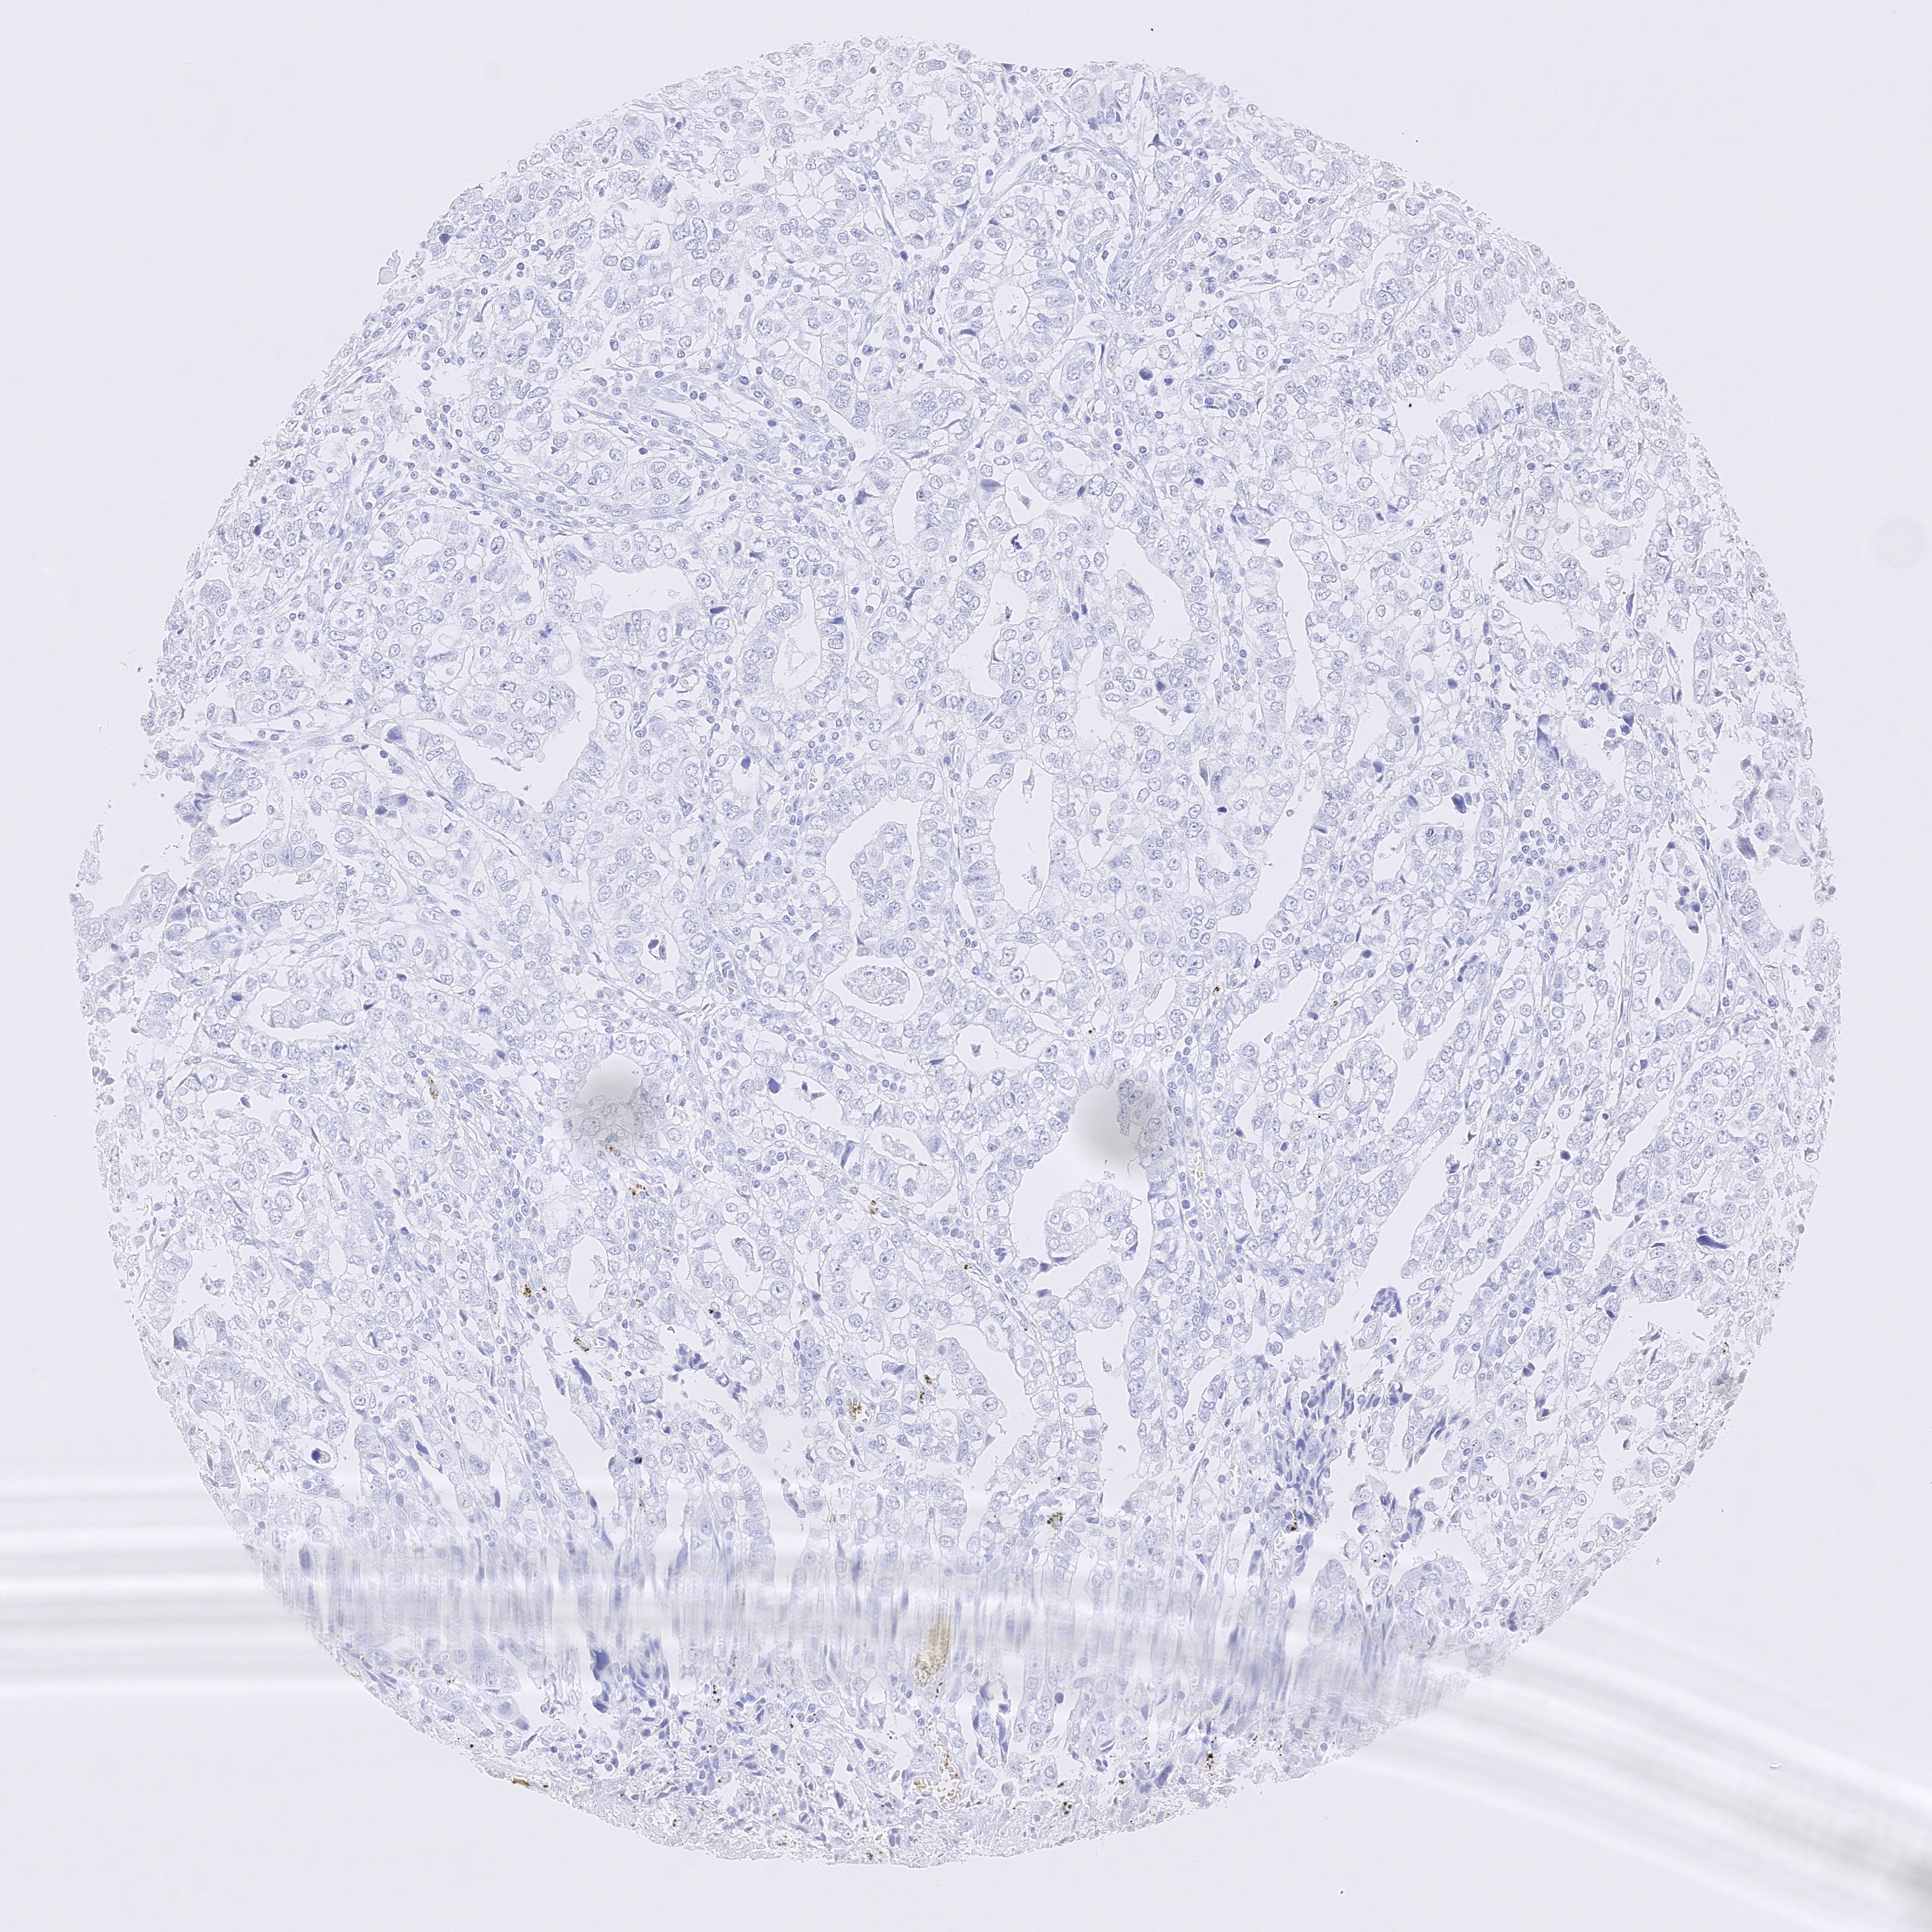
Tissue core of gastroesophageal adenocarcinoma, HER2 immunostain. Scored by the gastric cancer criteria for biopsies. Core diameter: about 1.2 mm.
HER2 IHC score 0, negative.